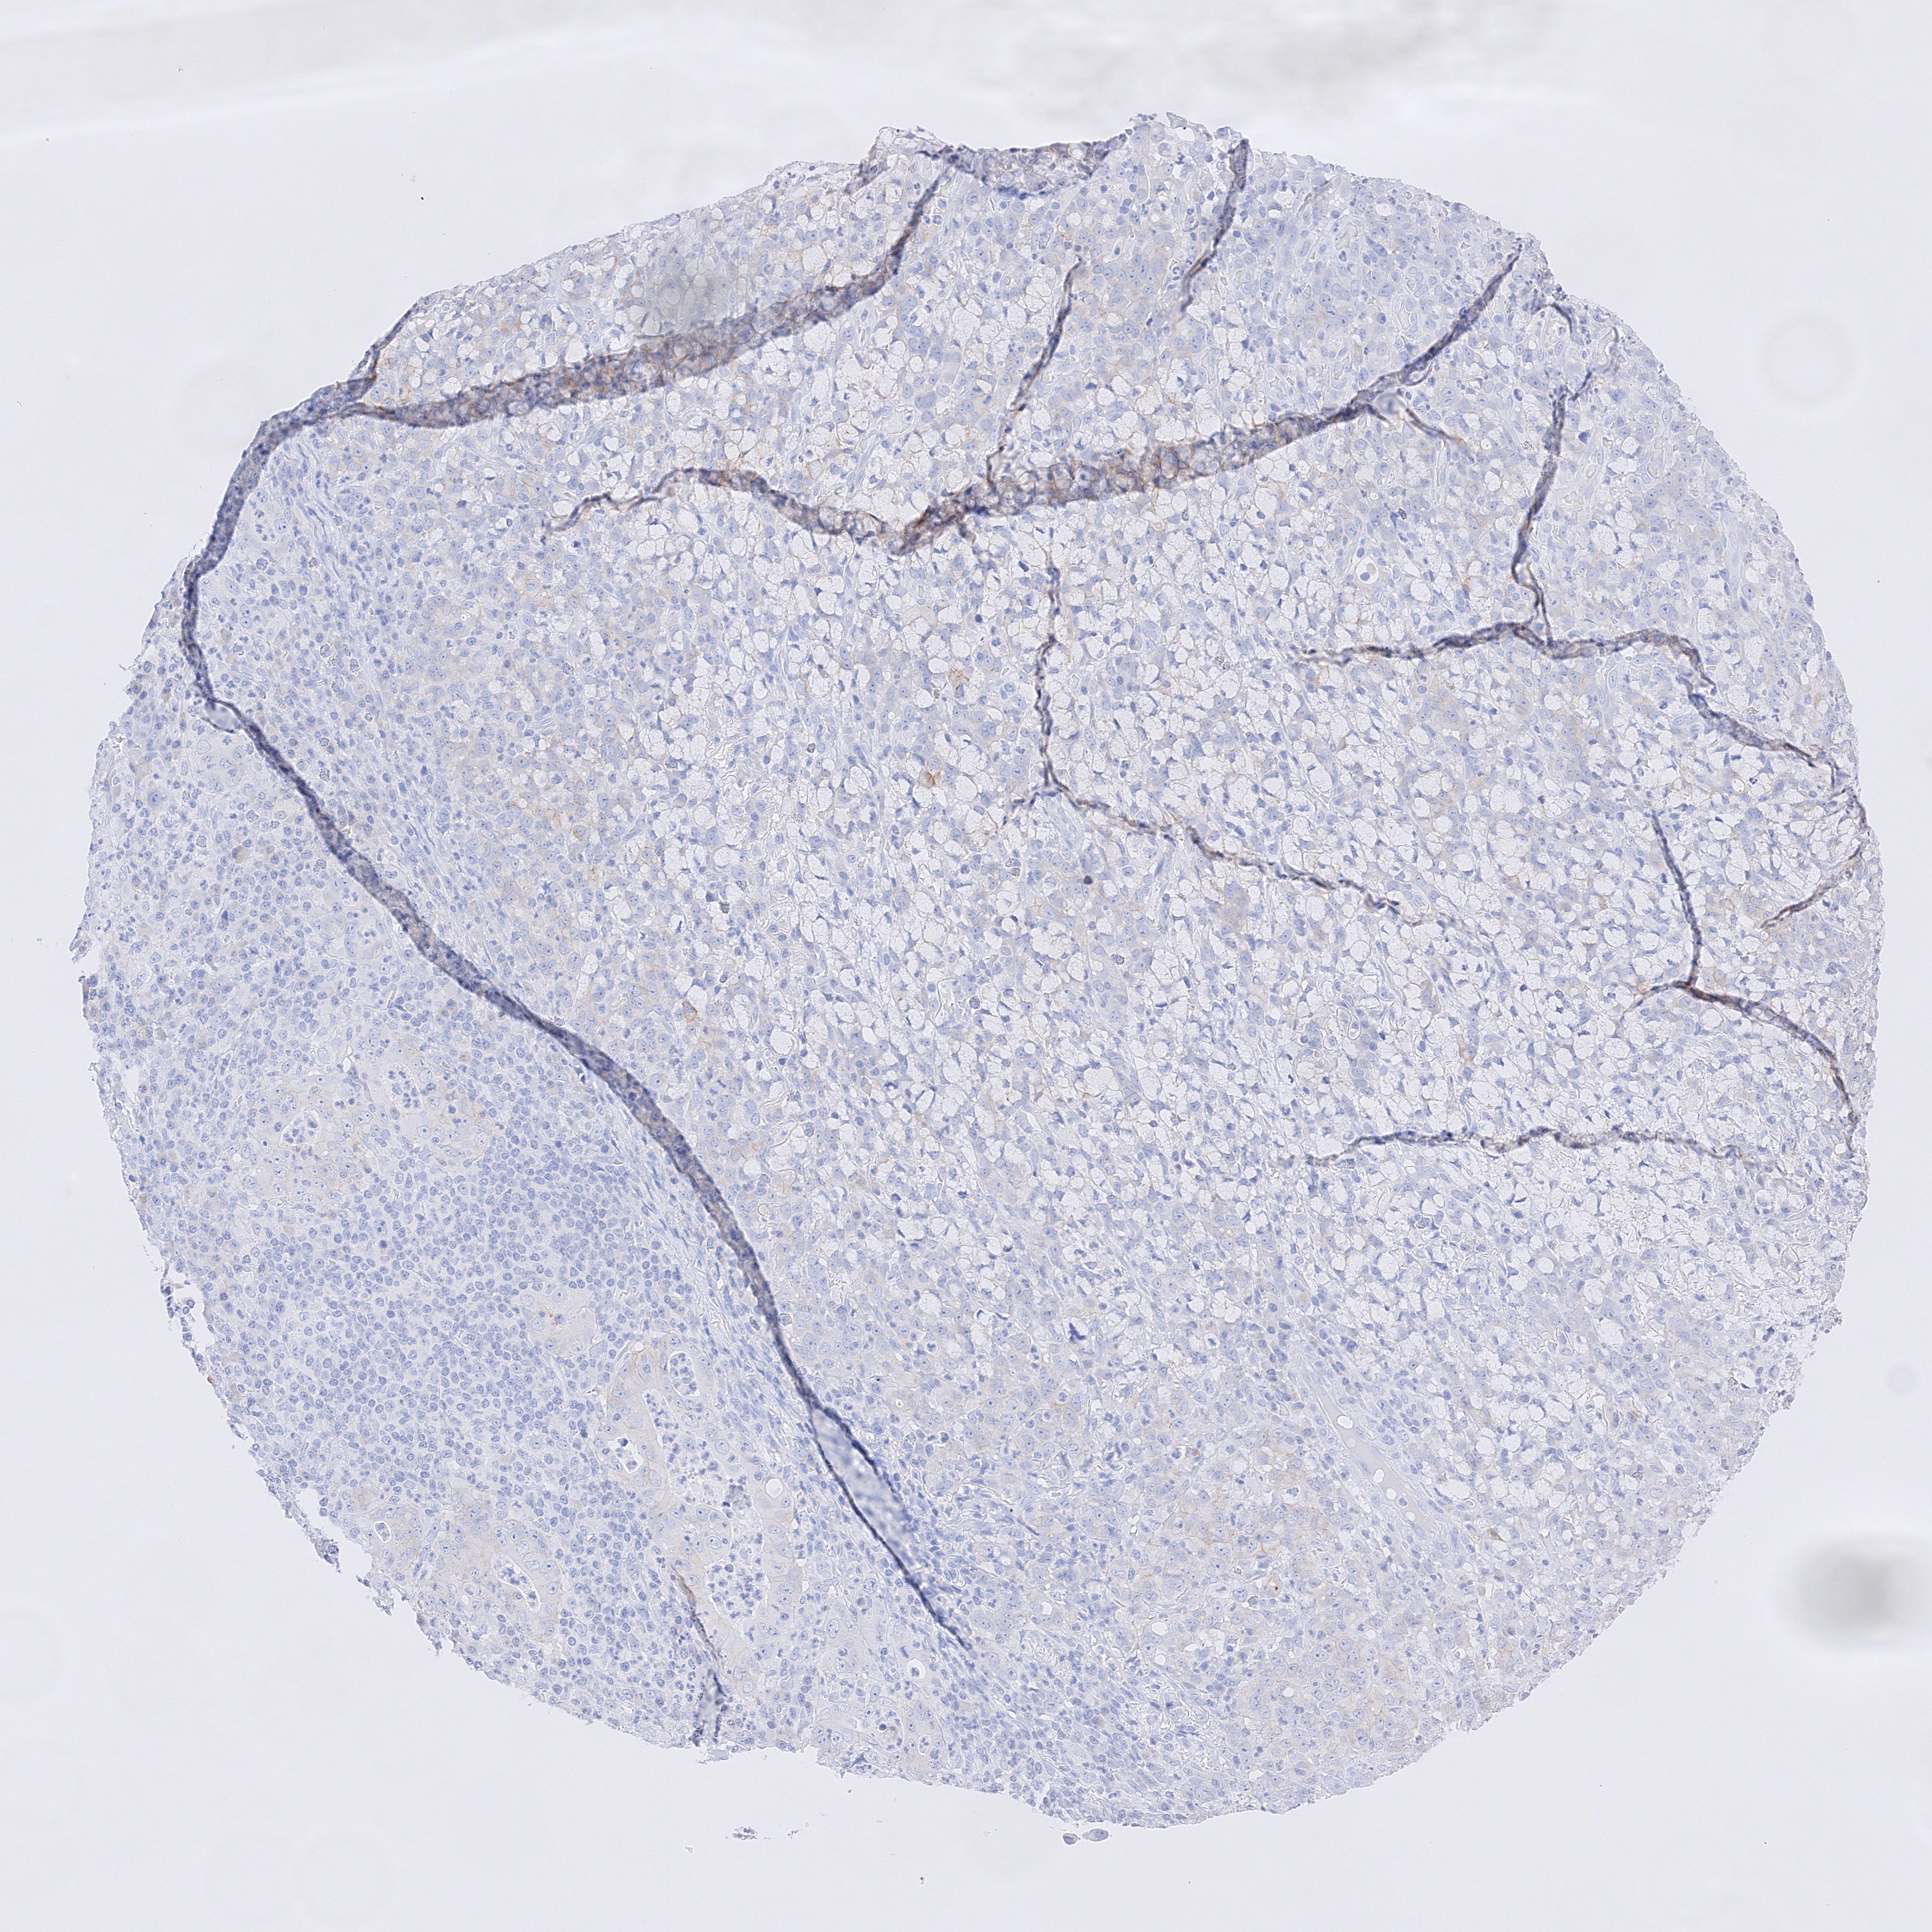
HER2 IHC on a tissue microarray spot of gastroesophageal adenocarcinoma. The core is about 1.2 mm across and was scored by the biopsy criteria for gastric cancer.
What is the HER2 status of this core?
HER2 status: negative.